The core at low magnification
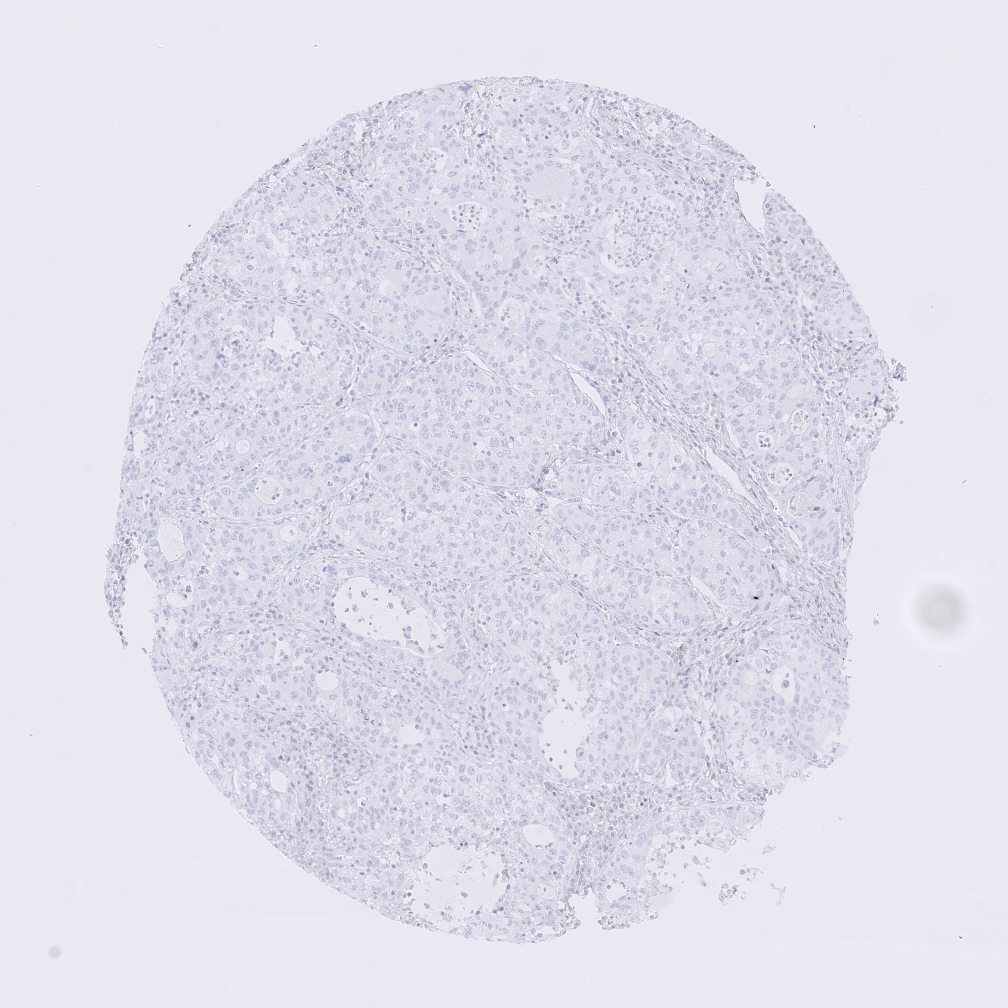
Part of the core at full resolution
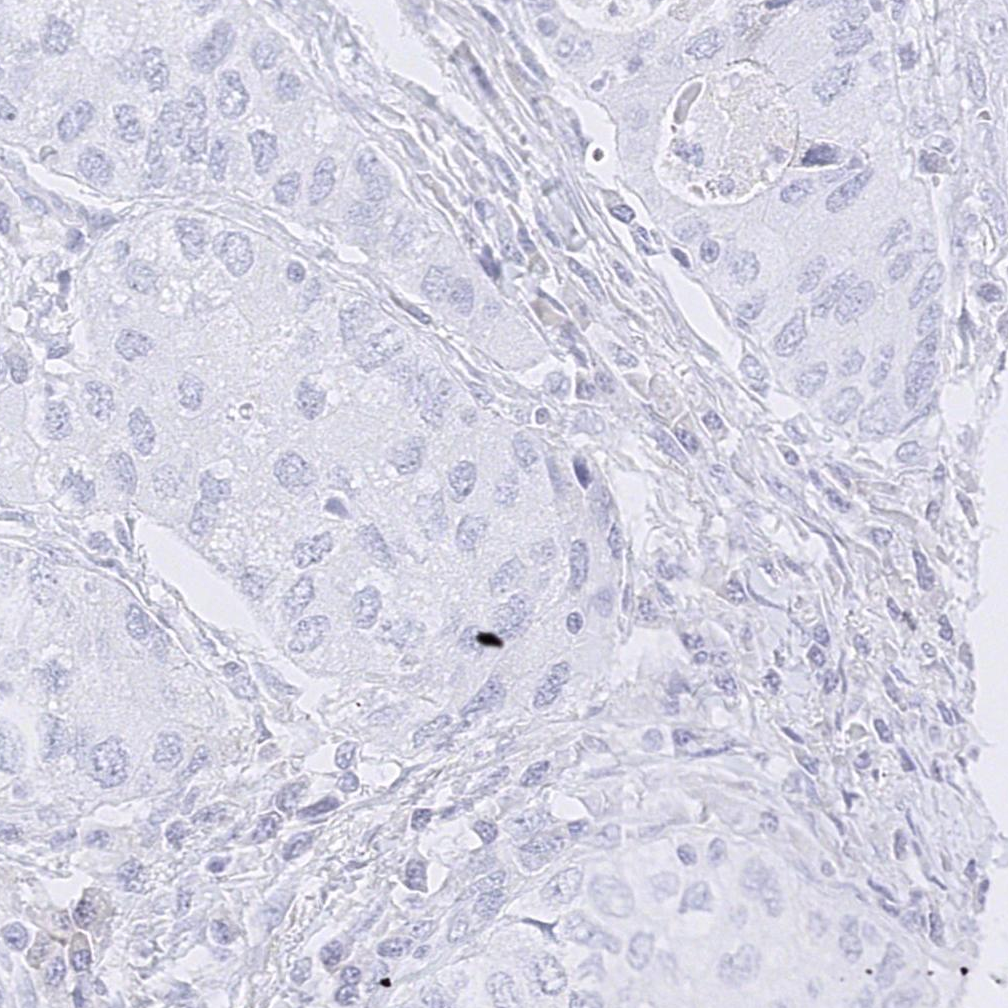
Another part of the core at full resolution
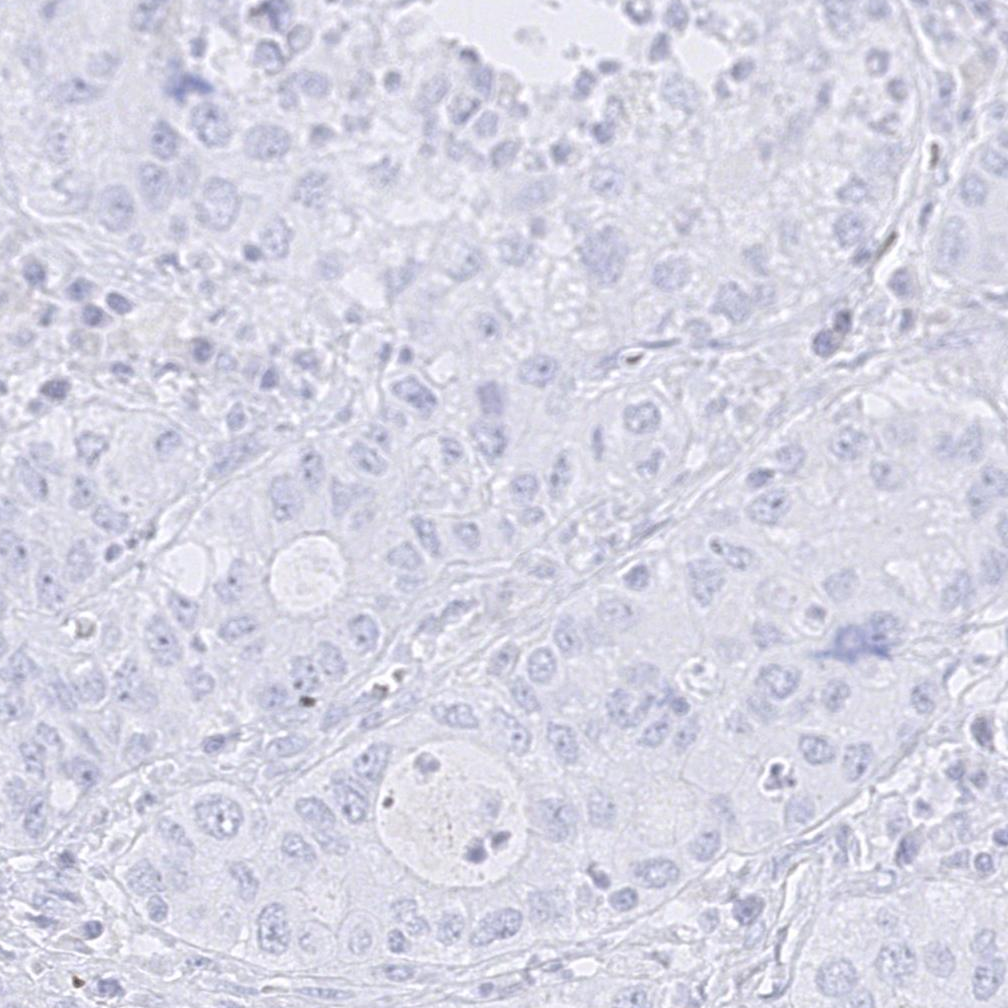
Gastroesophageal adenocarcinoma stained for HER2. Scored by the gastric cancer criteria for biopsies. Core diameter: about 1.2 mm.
Score 0, which is negative.